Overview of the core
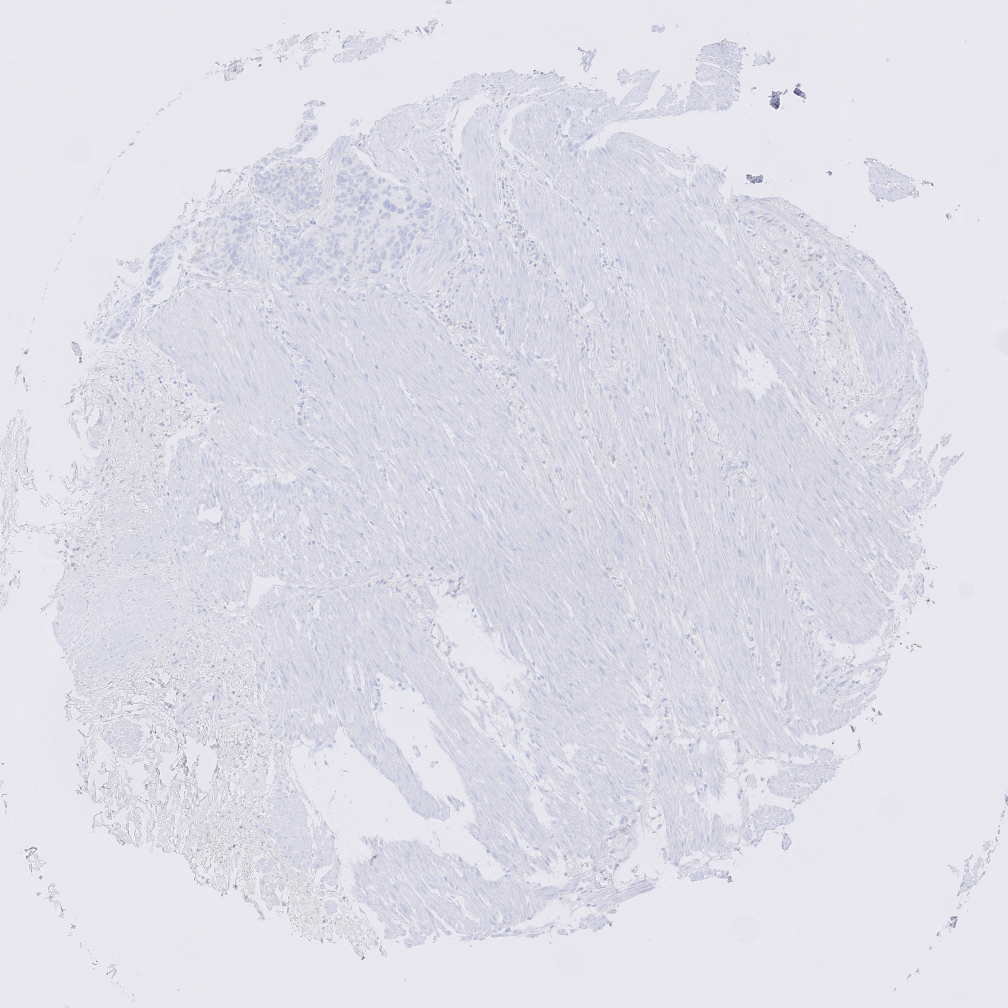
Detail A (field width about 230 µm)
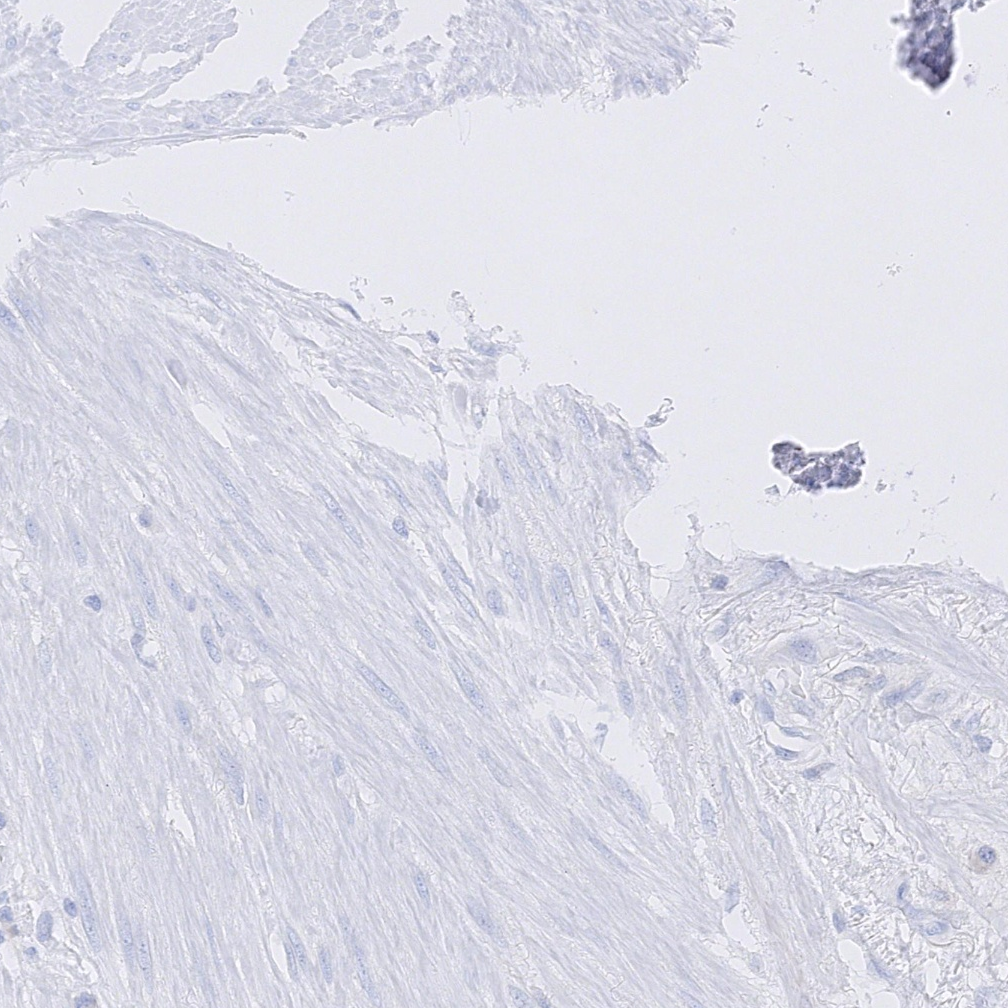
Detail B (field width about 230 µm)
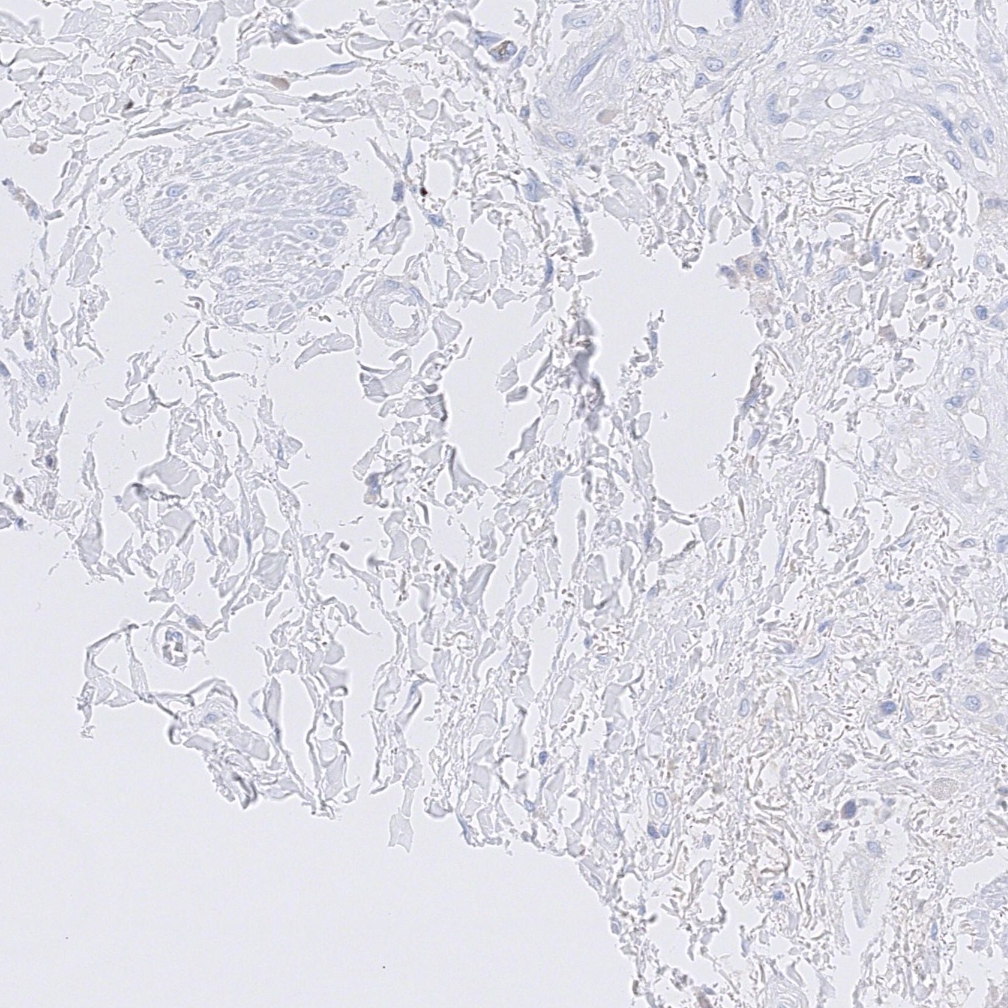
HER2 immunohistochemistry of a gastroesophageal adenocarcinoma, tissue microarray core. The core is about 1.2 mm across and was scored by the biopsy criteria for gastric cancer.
The core is HER2-negative.